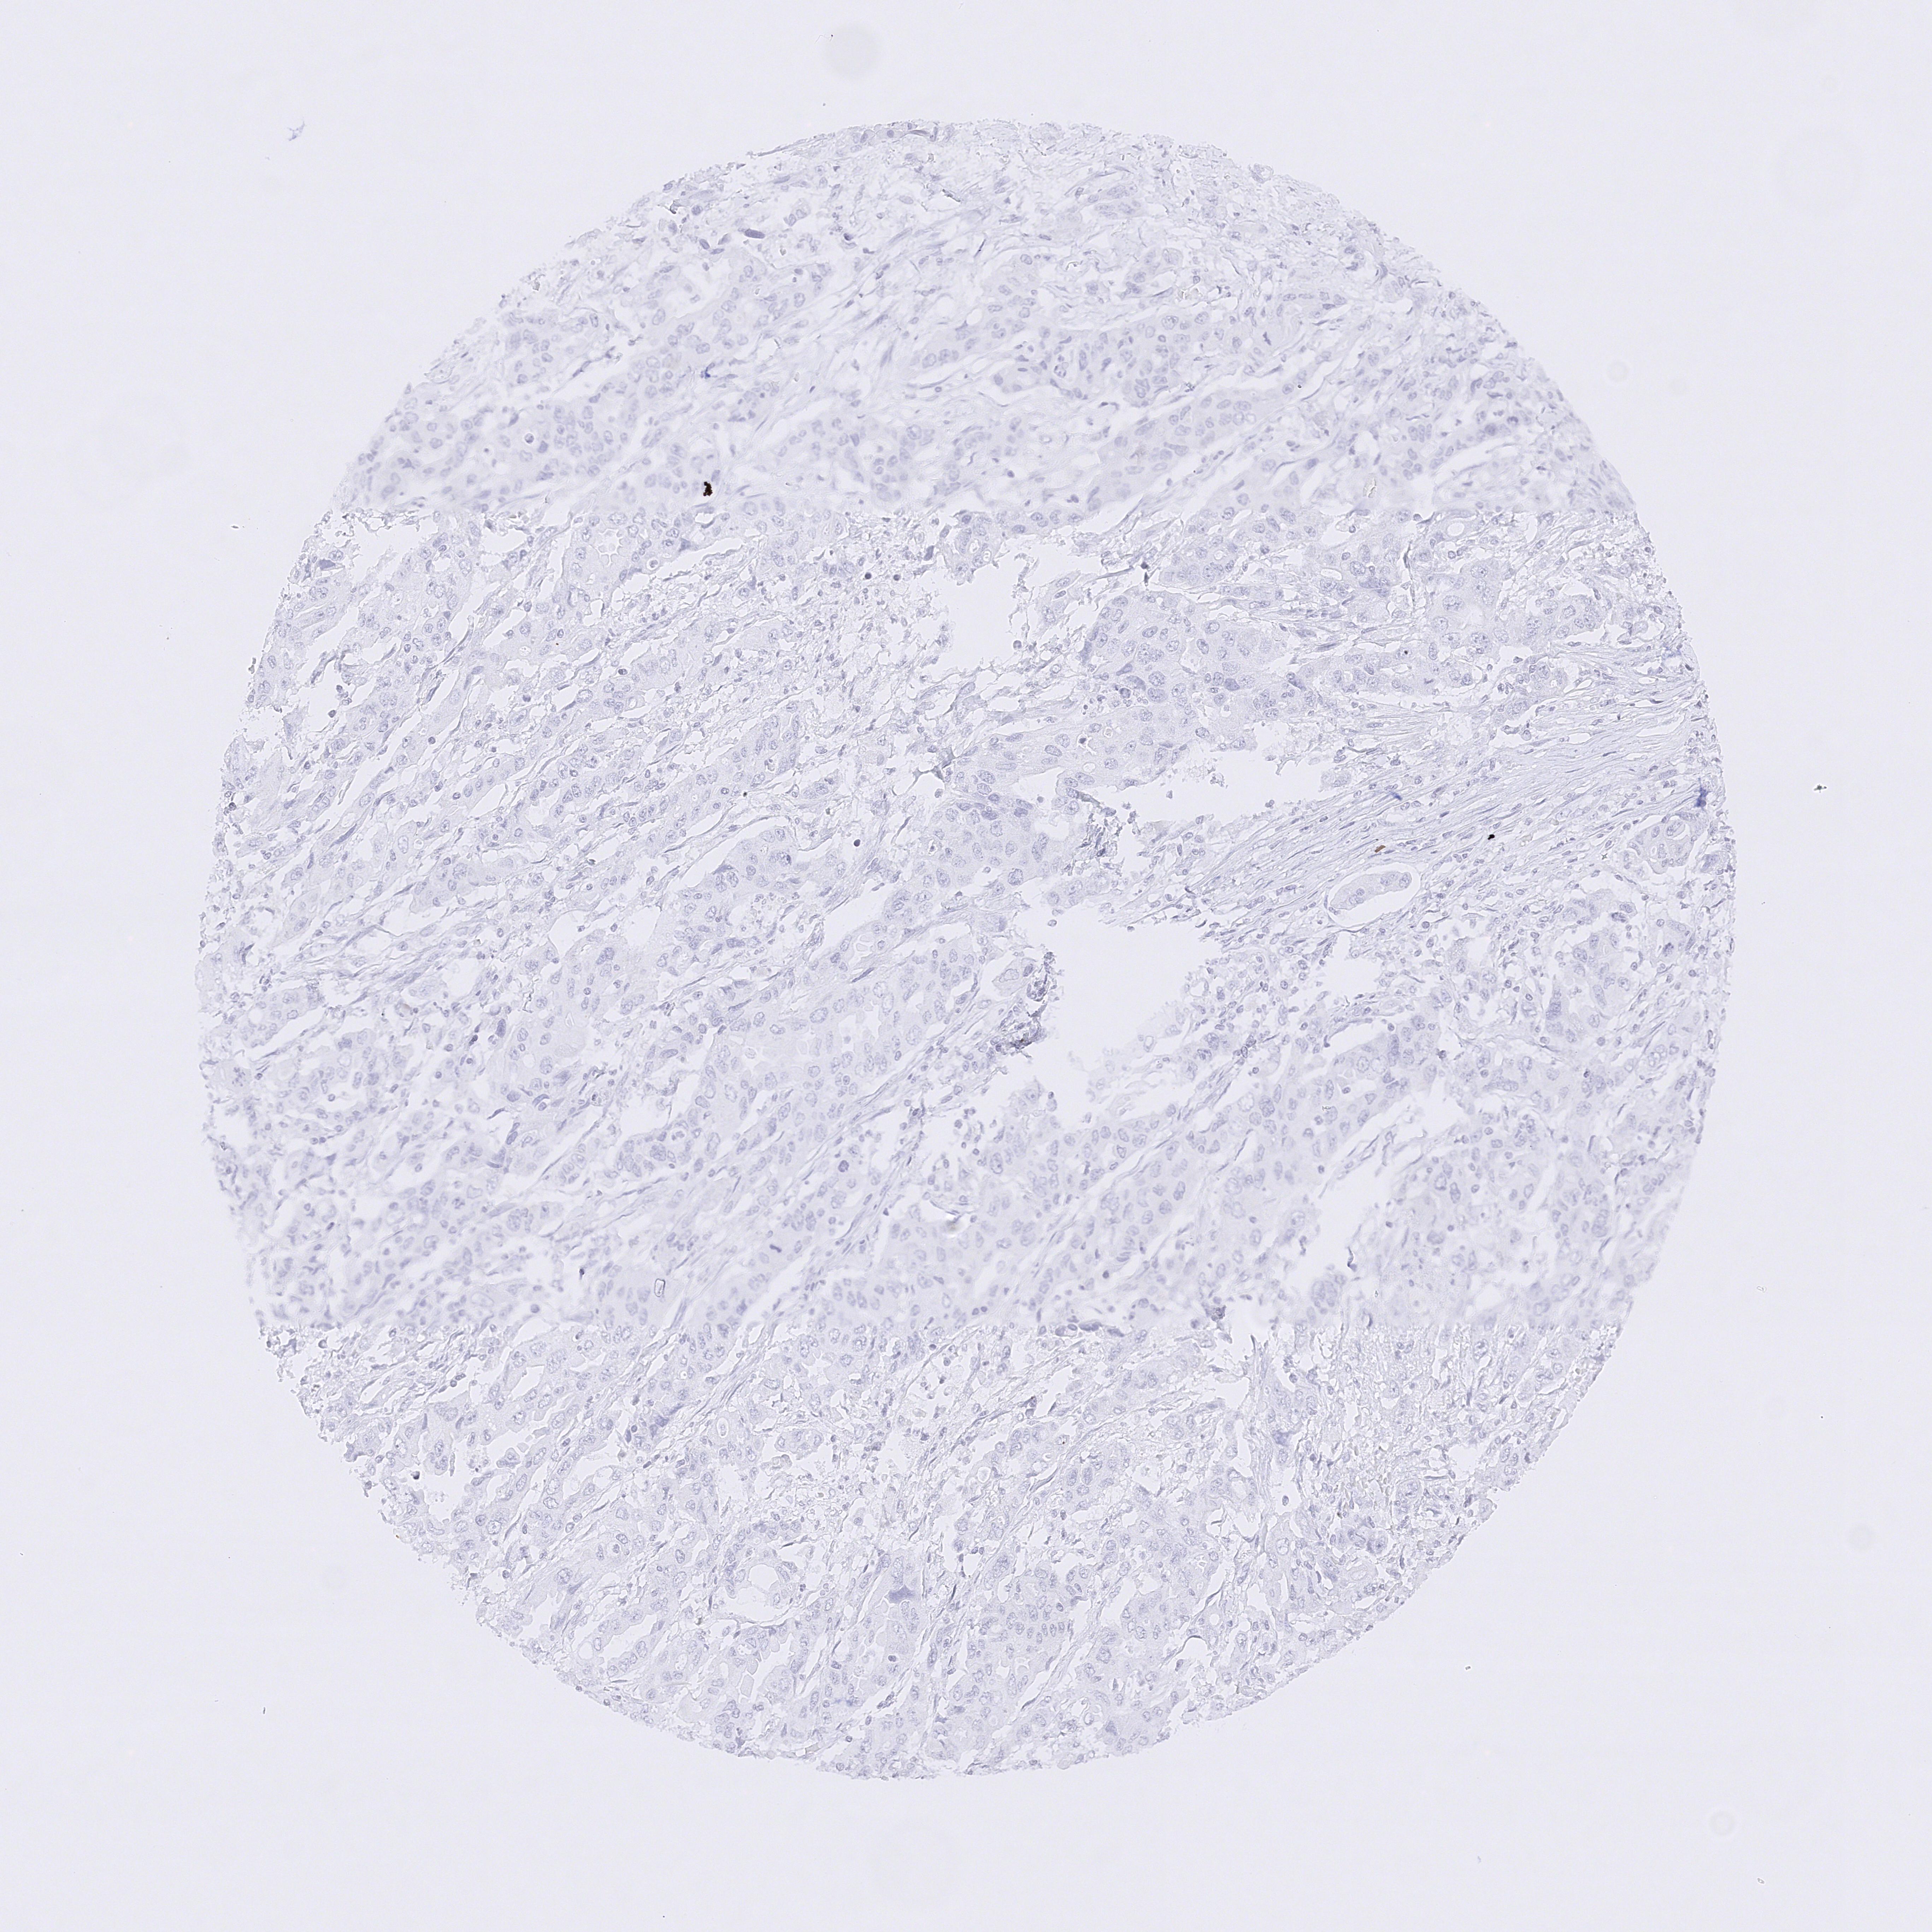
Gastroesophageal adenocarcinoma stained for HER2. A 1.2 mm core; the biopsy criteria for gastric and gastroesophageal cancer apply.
HER2 IHC score: 0 (negative).